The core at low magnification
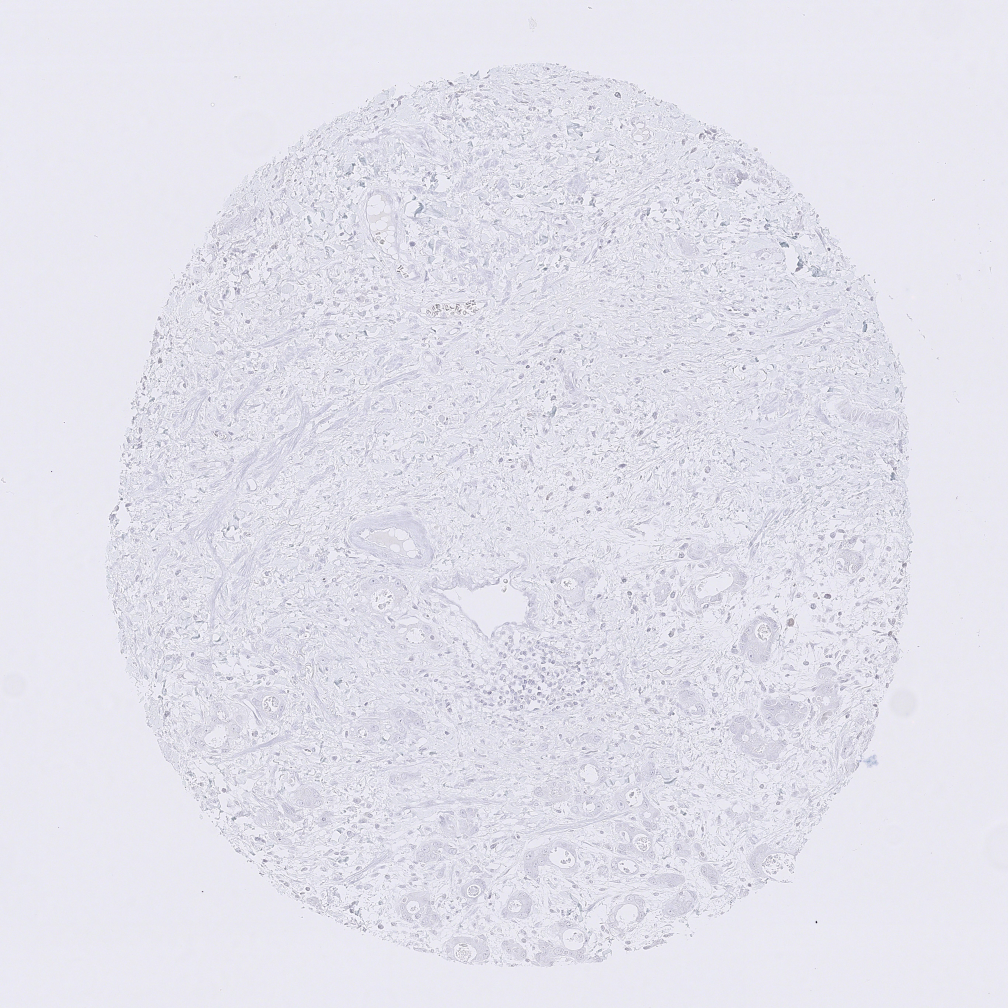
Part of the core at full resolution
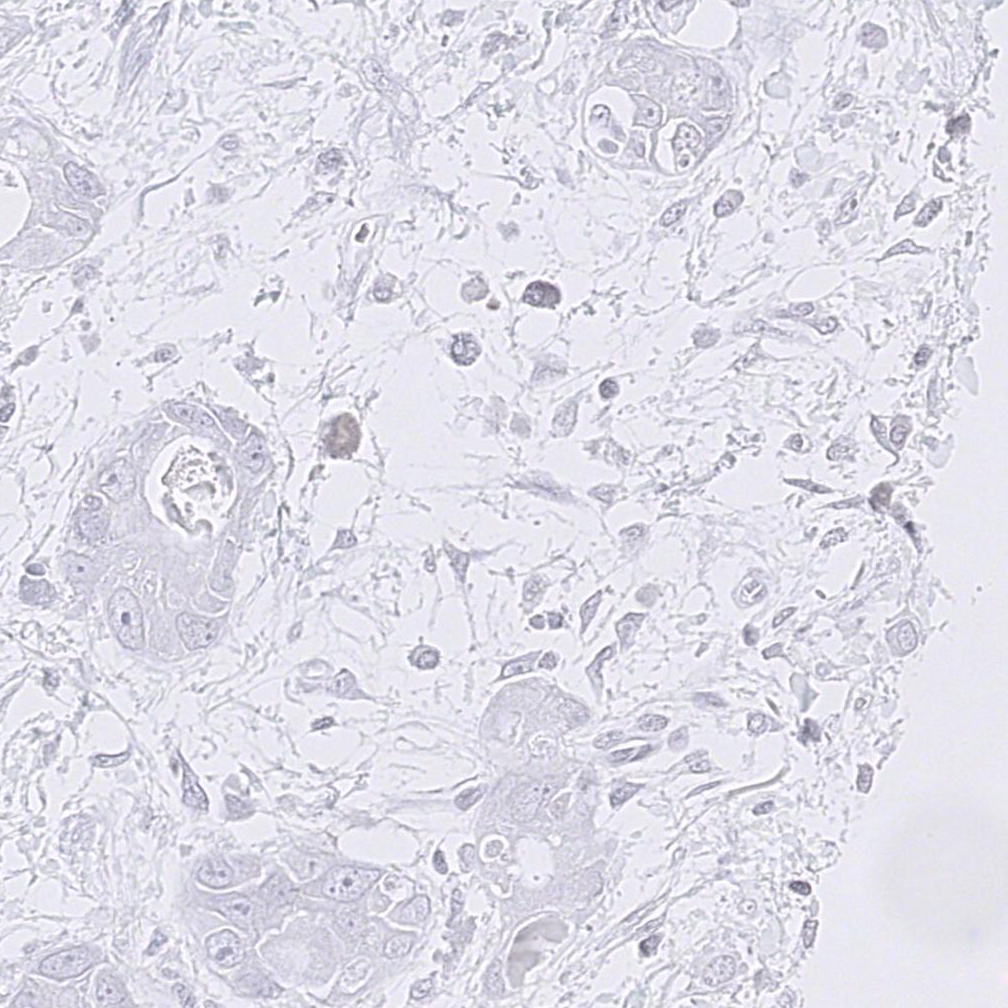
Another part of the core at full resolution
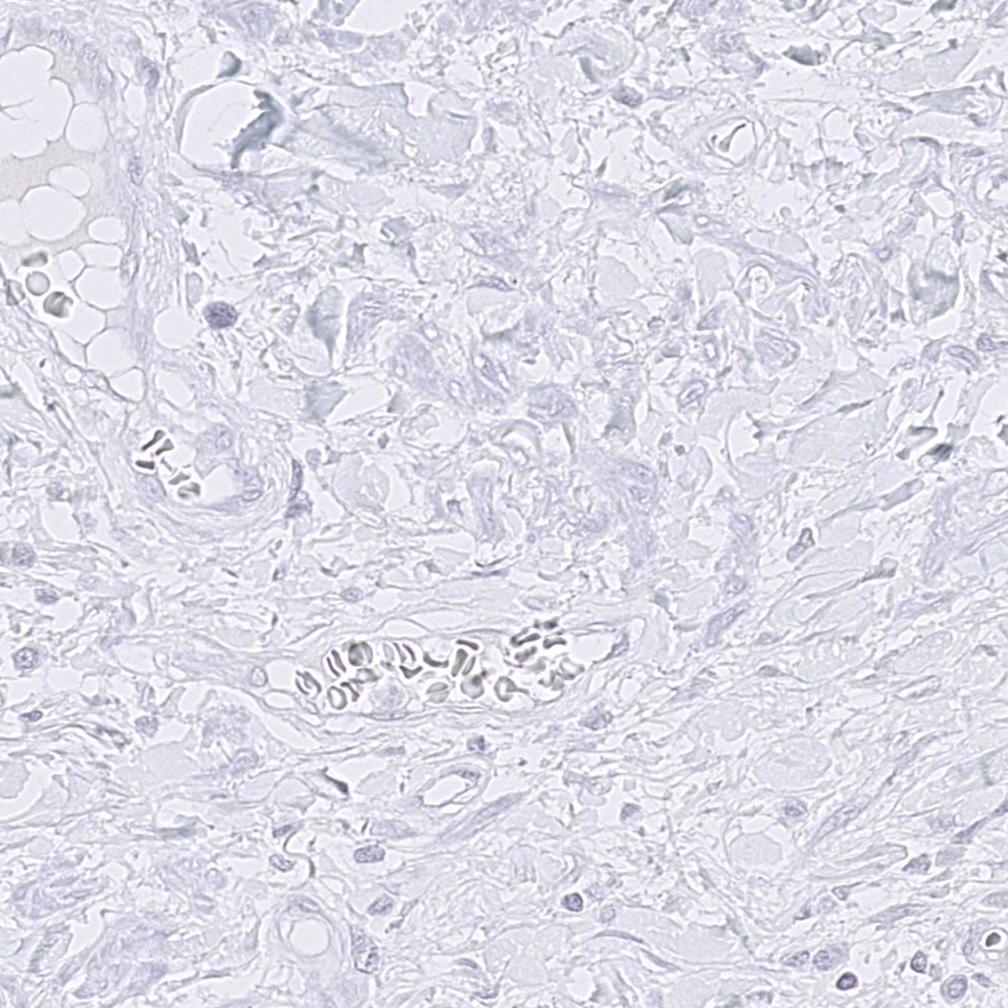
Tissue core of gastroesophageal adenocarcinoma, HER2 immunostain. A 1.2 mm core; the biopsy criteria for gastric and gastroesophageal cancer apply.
HER2 IHC score: 1+ (negative).